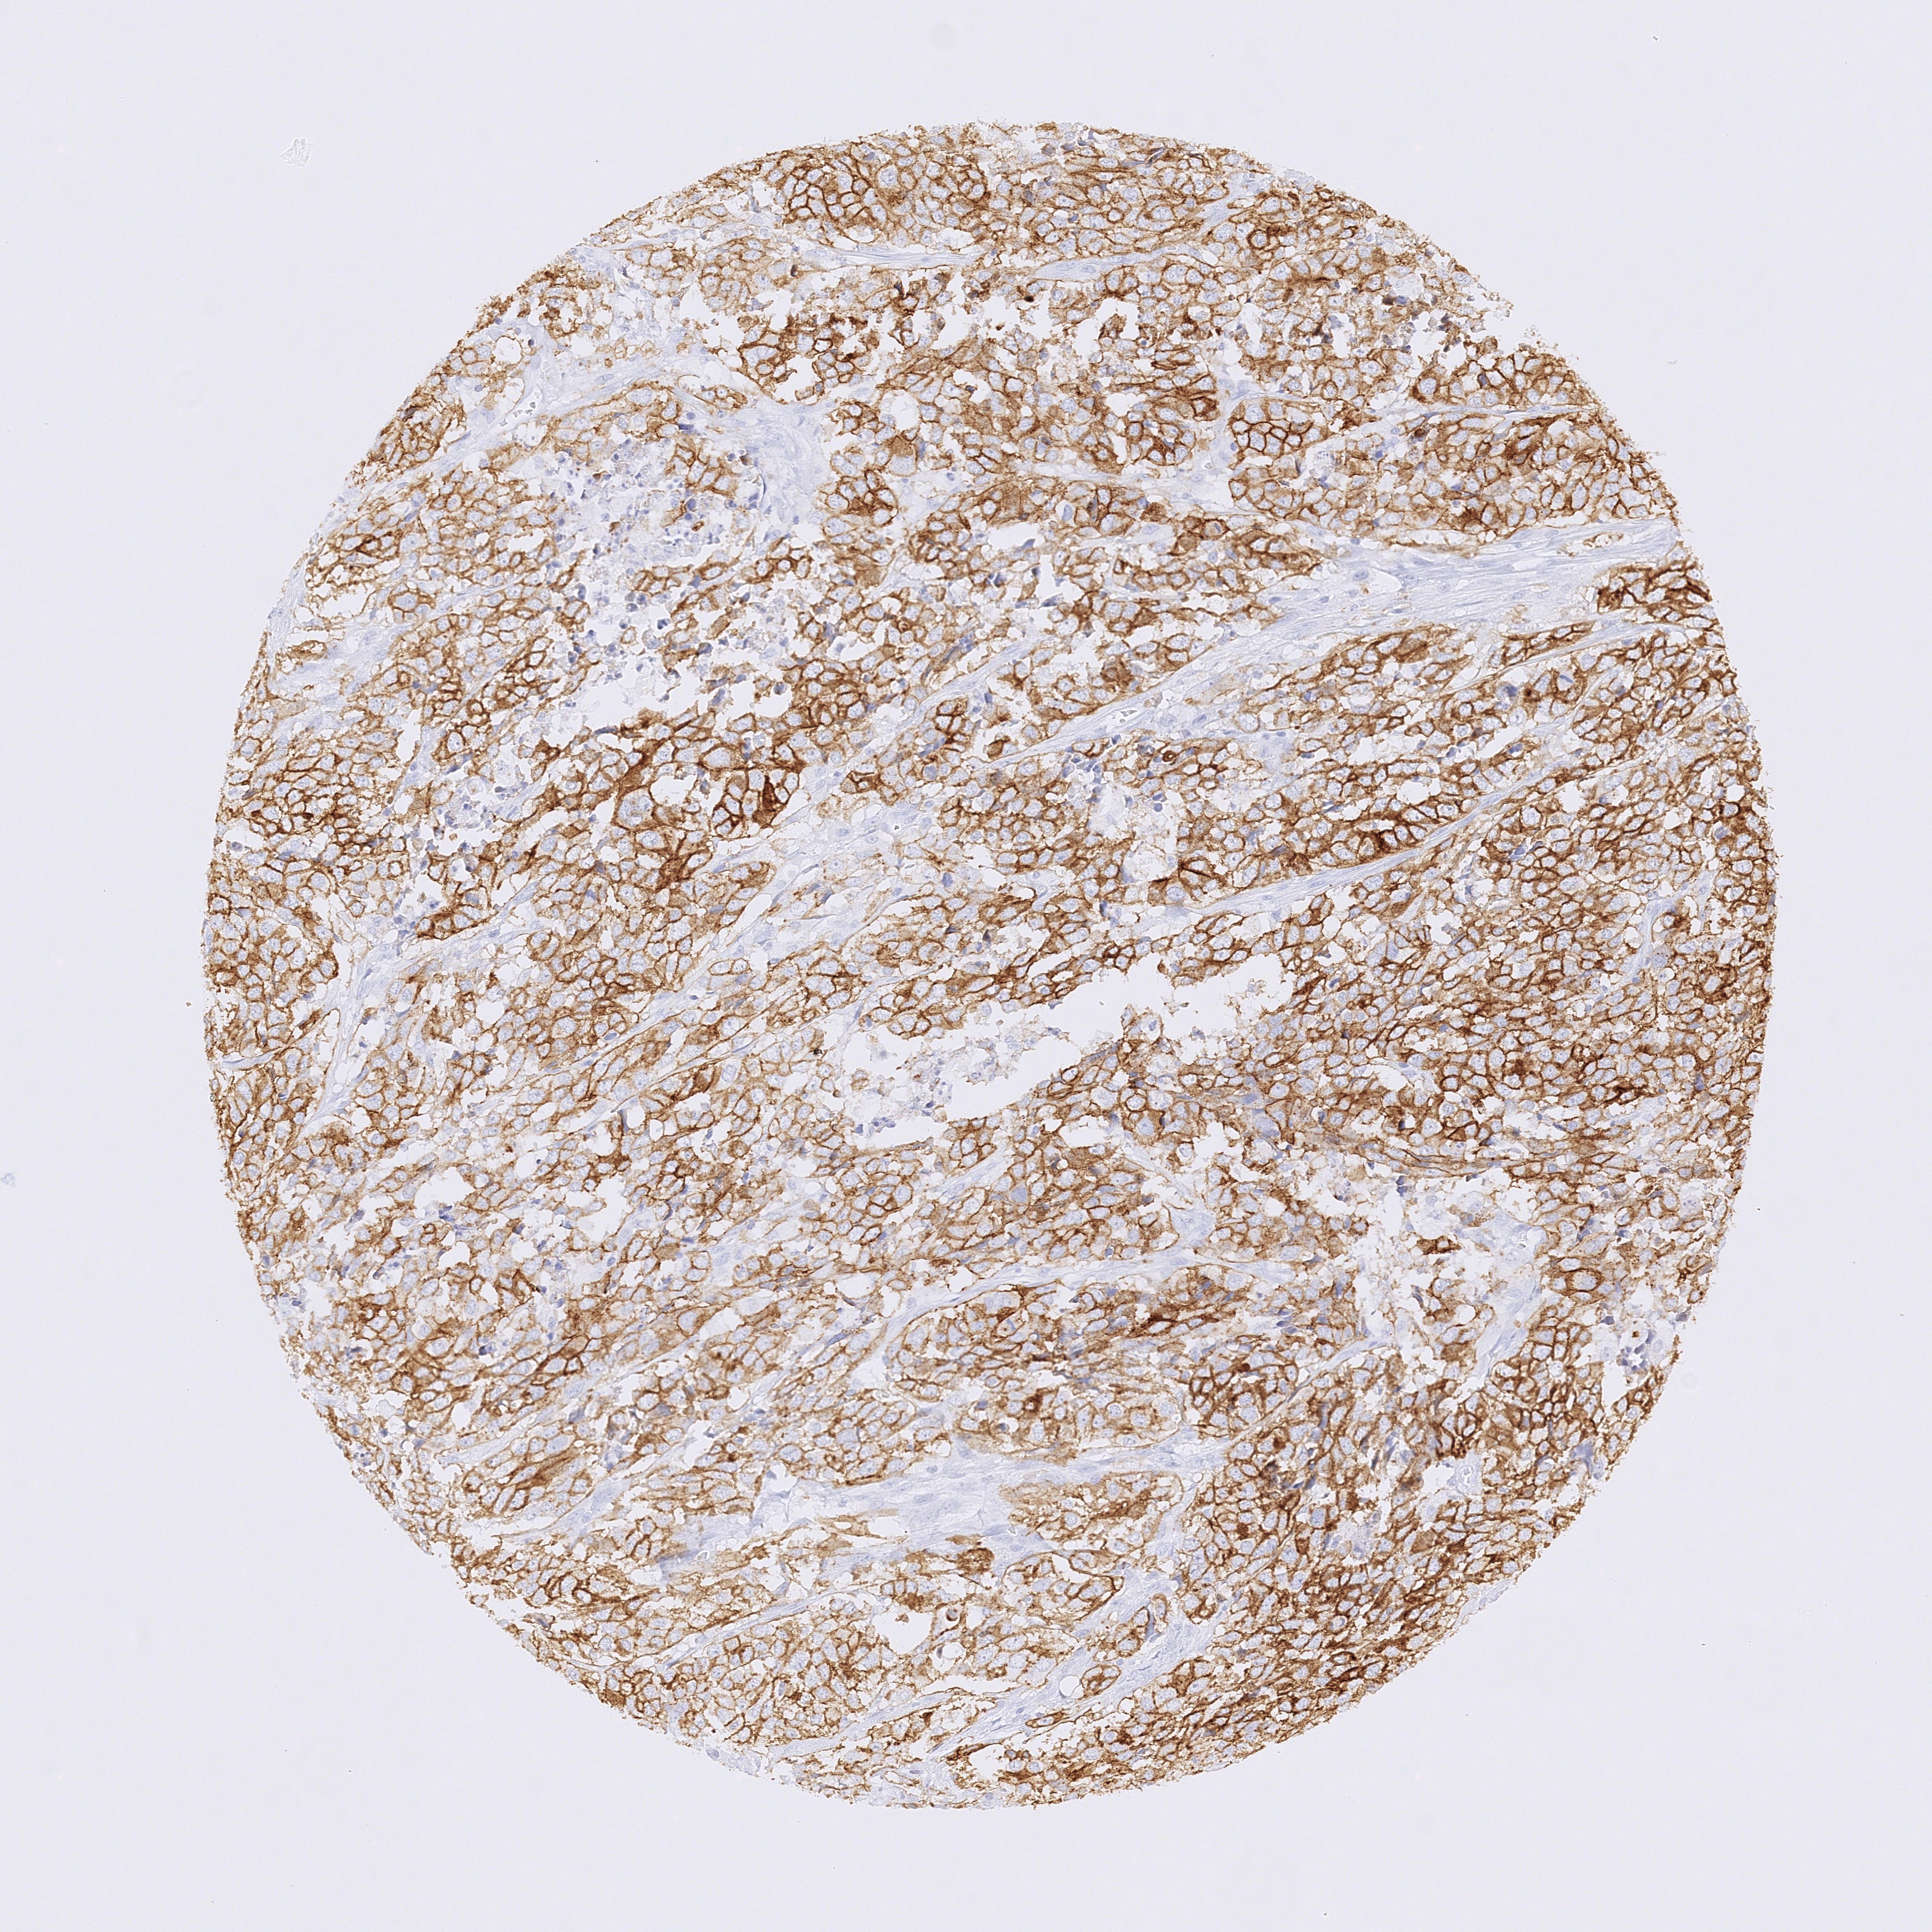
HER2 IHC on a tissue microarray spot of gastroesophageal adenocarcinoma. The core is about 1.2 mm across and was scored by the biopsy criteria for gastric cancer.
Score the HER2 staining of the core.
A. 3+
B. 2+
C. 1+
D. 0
A. 3+